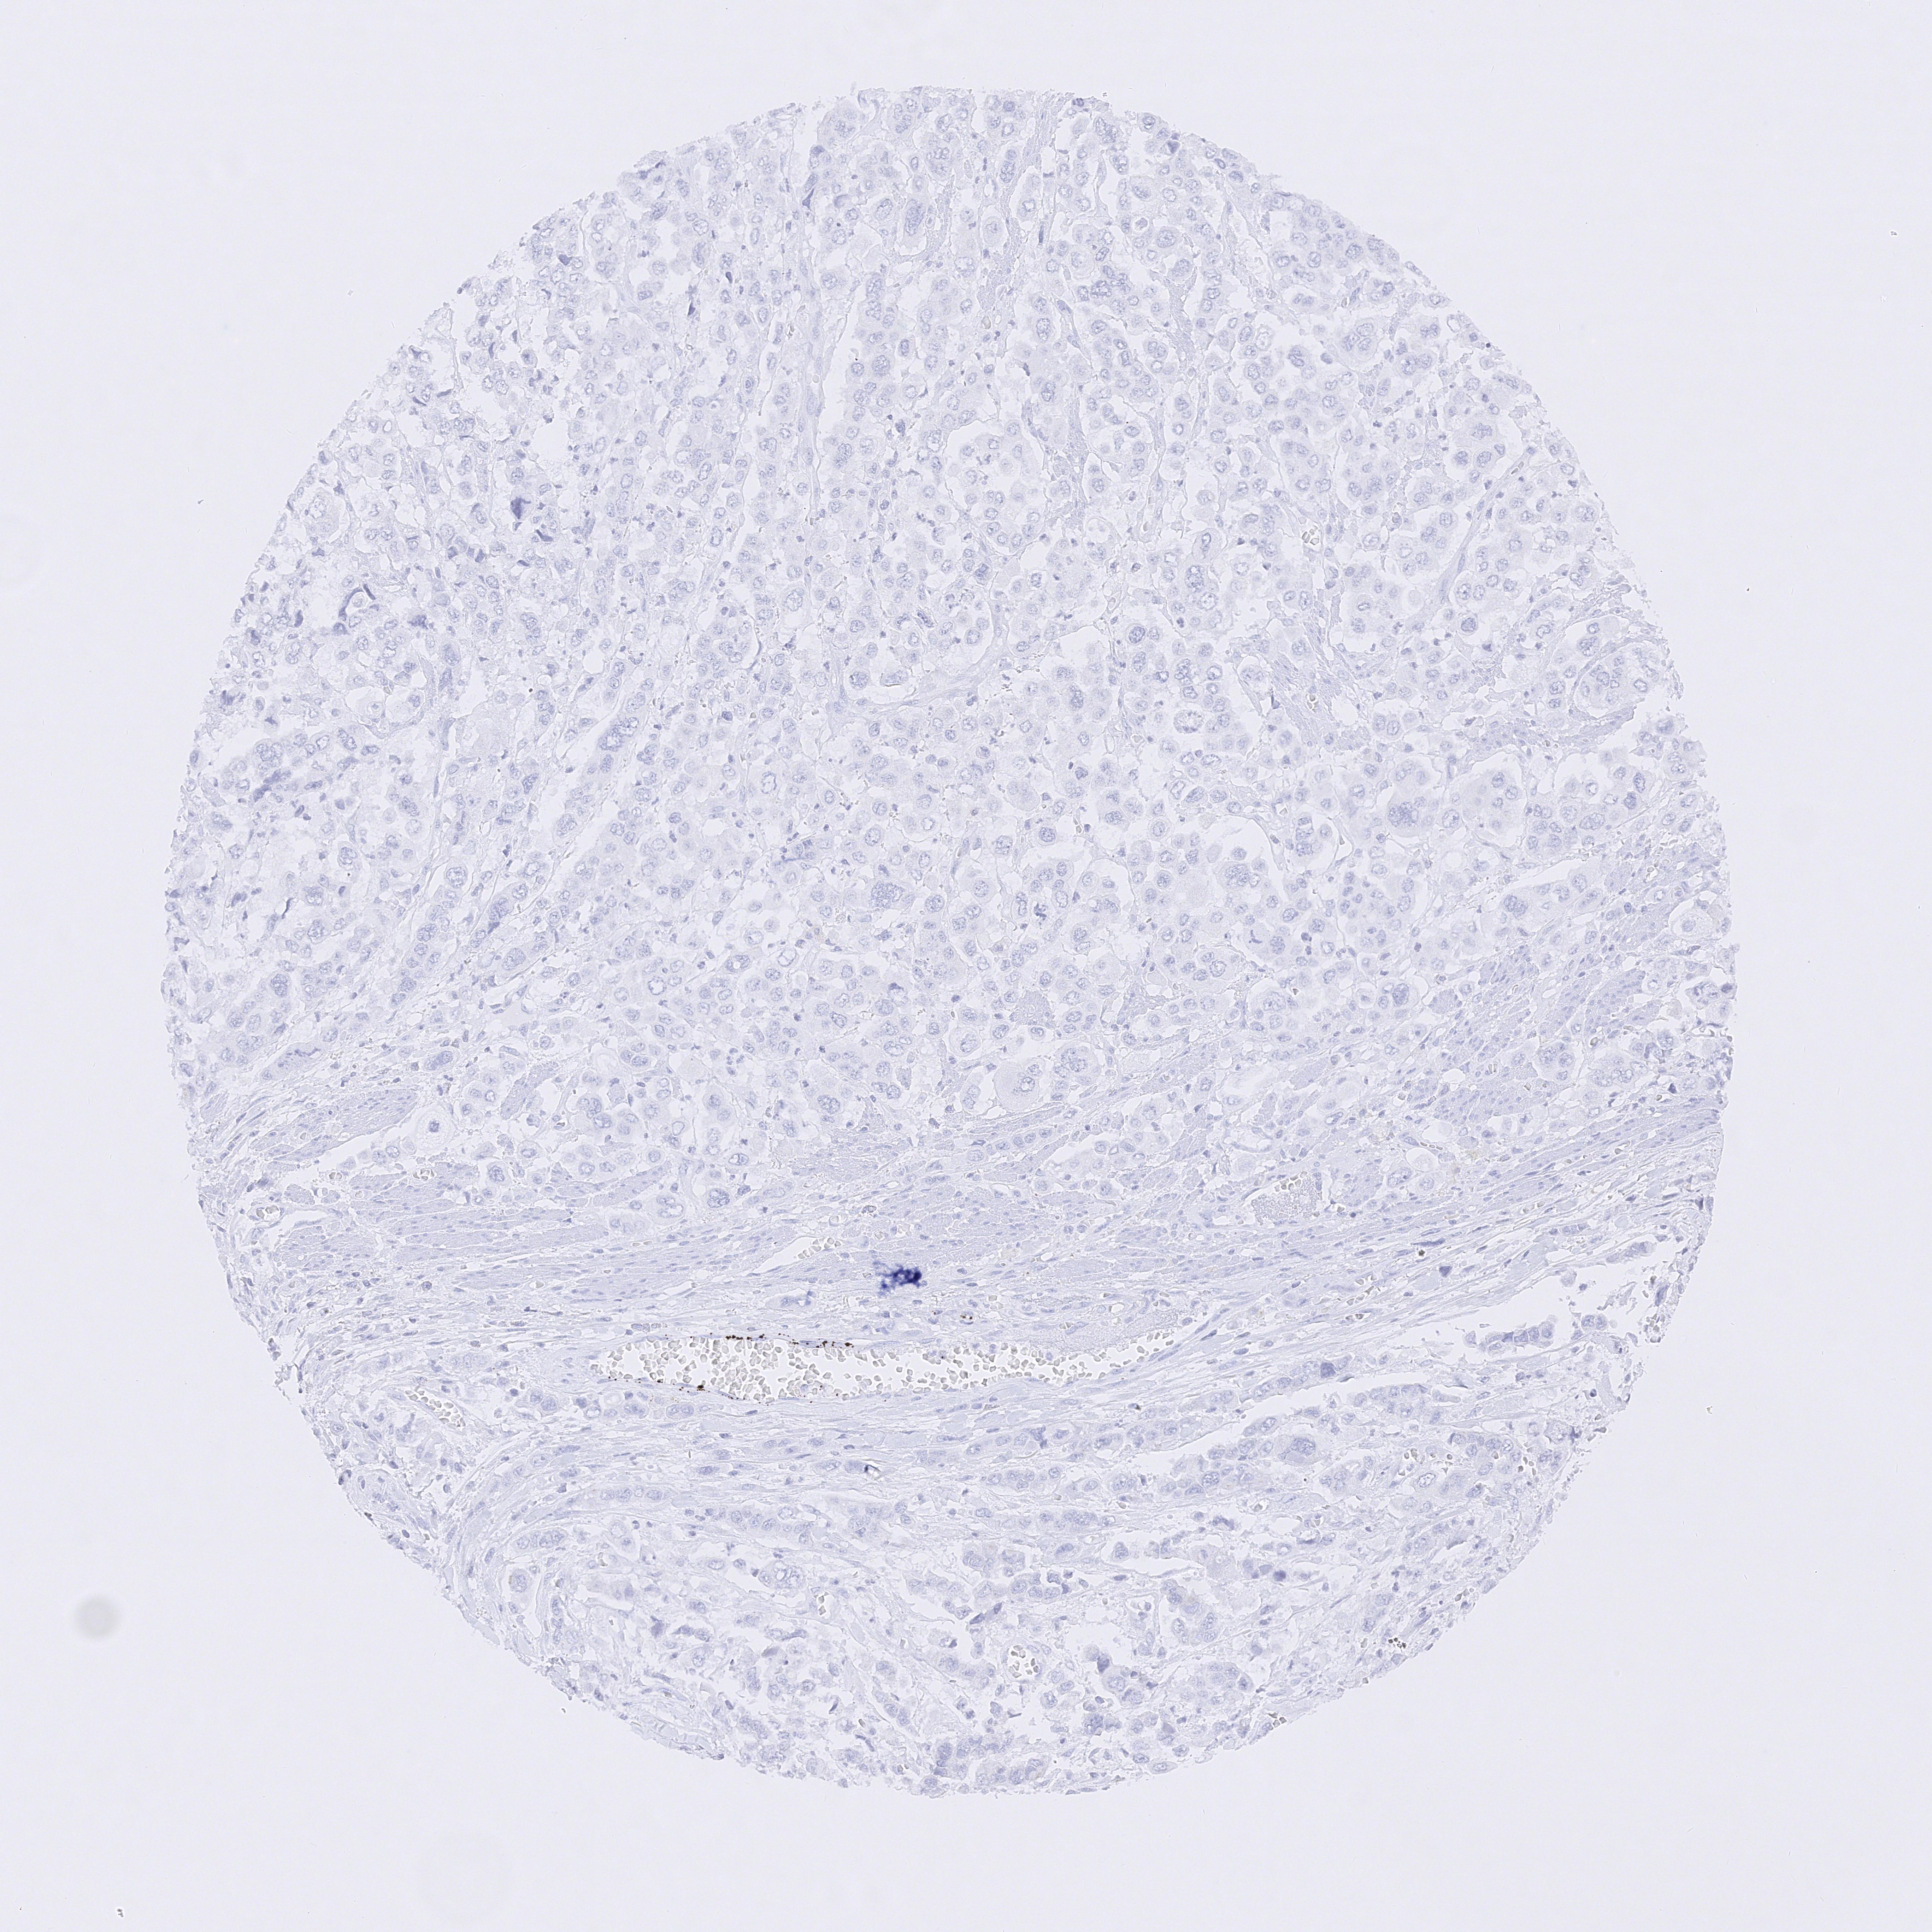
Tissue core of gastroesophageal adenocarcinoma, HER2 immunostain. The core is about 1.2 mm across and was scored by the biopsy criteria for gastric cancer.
HER2 IHC score: 0
Interpretation: negative